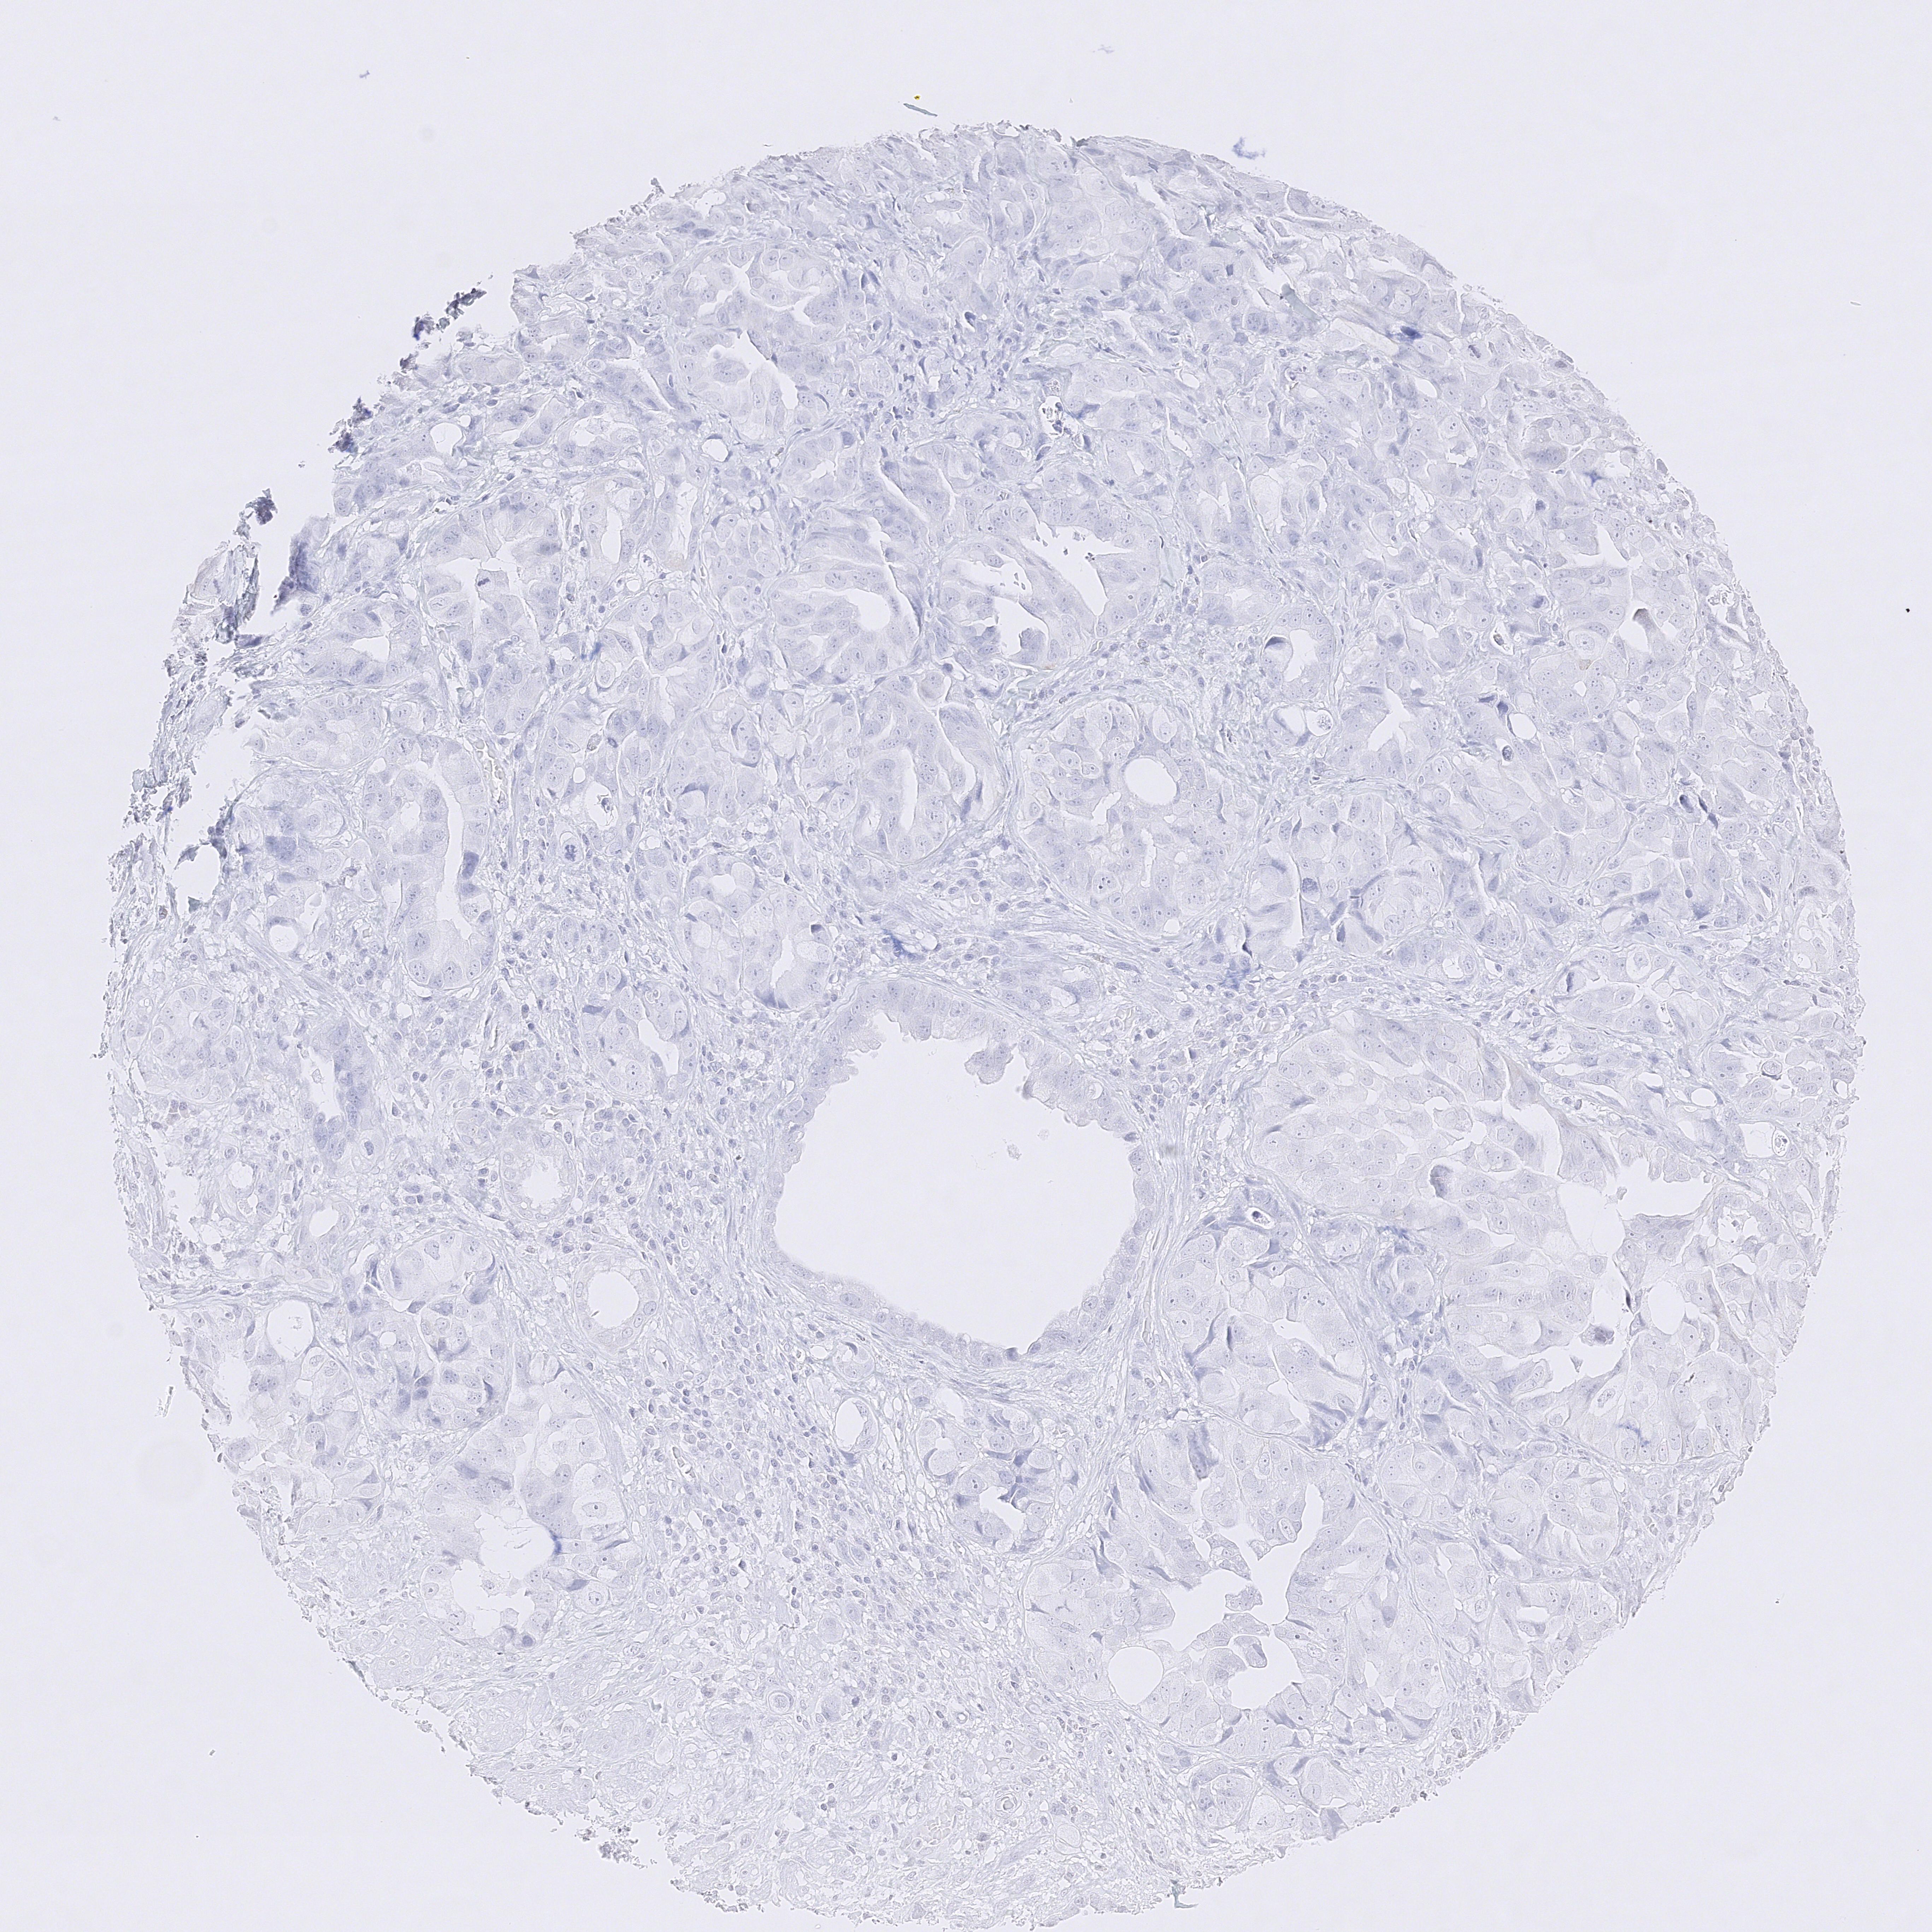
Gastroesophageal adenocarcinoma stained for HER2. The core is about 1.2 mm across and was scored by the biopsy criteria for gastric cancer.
{"her2_ihc_score": "0", "interpretation": "negative"}